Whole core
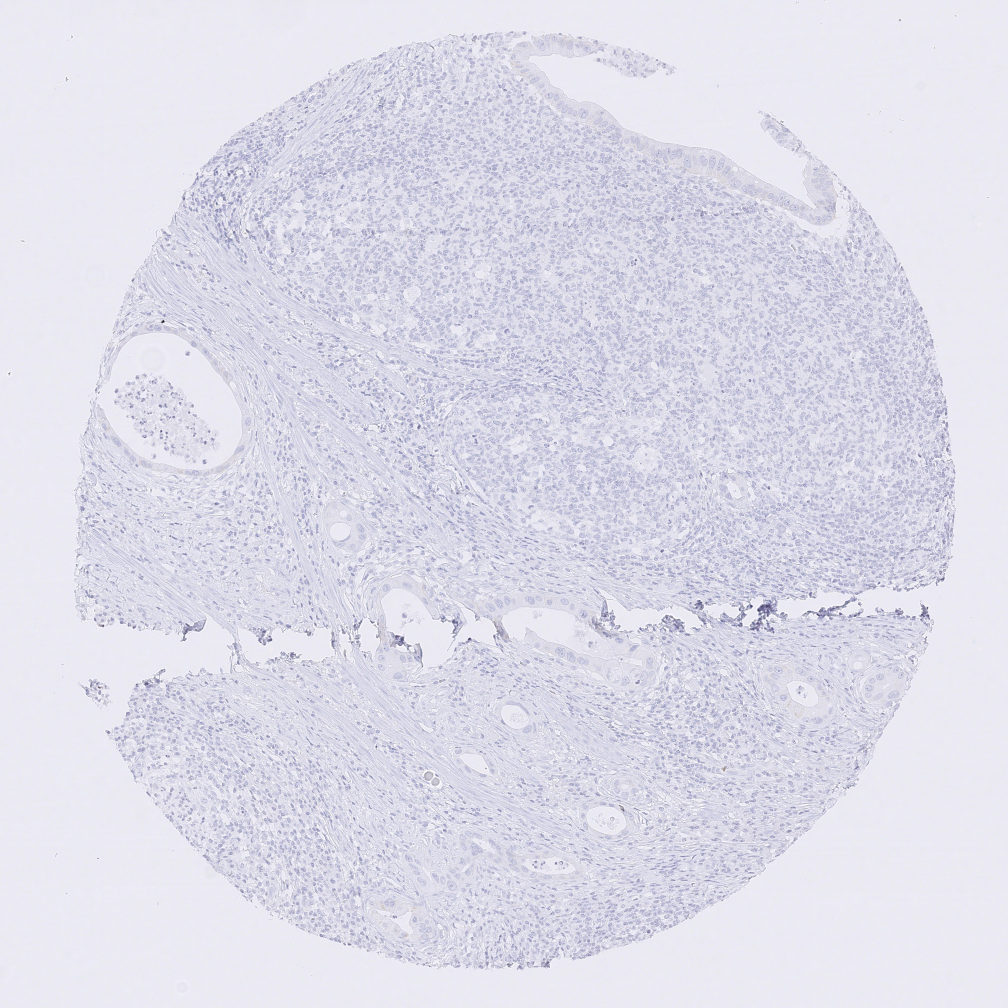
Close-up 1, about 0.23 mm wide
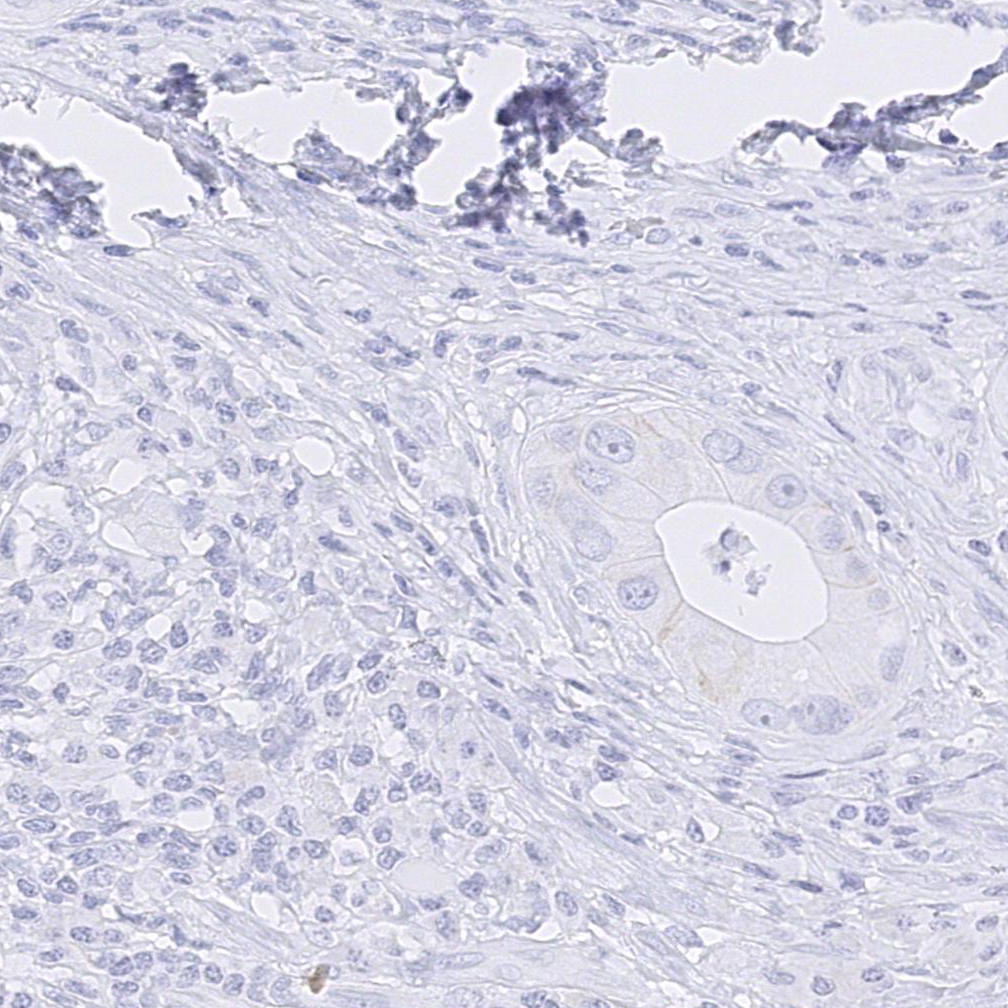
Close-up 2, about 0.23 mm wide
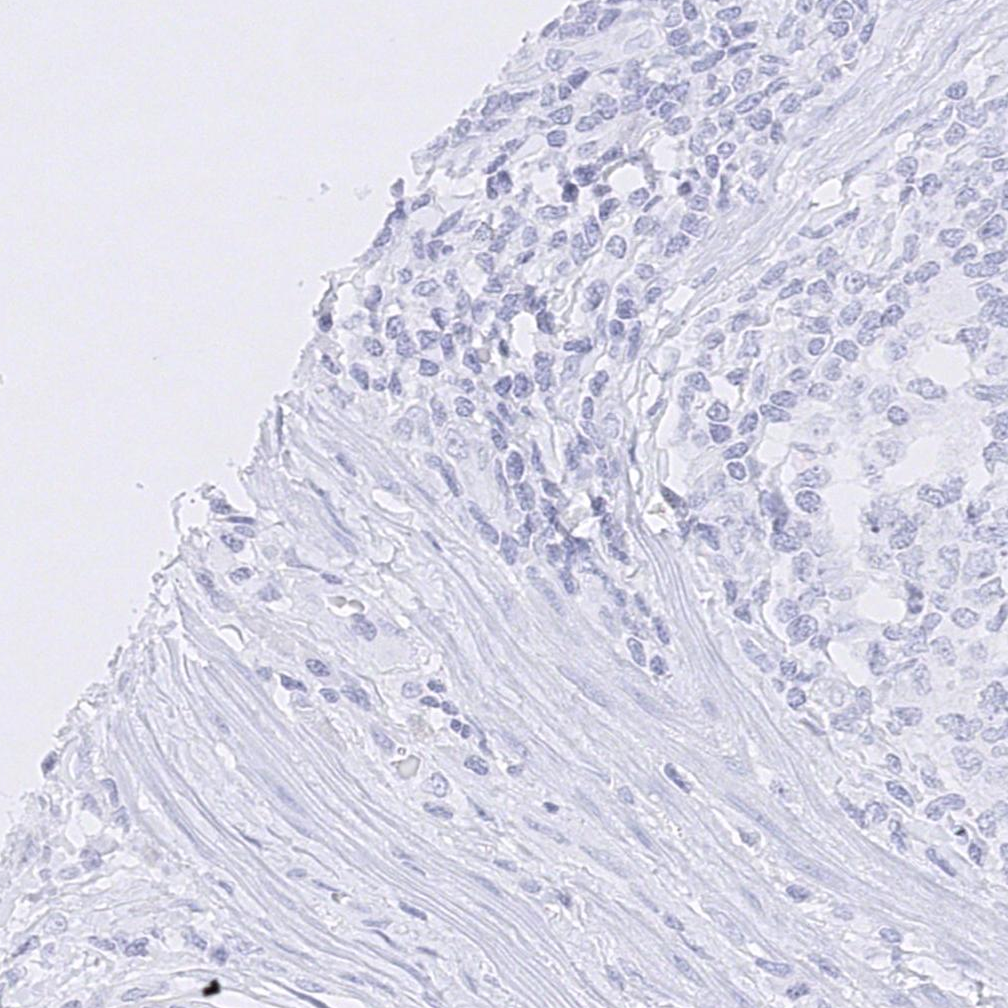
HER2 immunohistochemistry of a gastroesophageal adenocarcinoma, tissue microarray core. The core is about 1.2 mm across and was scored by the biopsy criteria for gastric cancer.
HER2 score: 0
Interpretation: negative